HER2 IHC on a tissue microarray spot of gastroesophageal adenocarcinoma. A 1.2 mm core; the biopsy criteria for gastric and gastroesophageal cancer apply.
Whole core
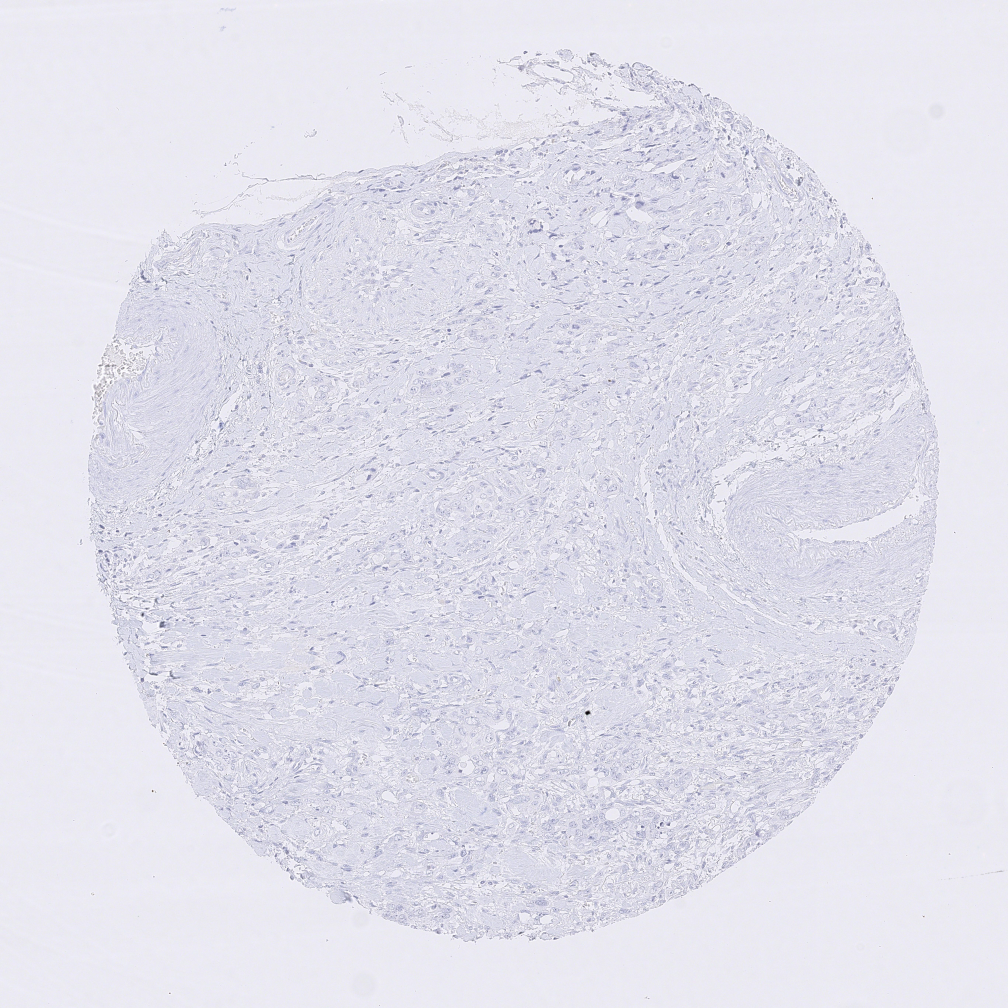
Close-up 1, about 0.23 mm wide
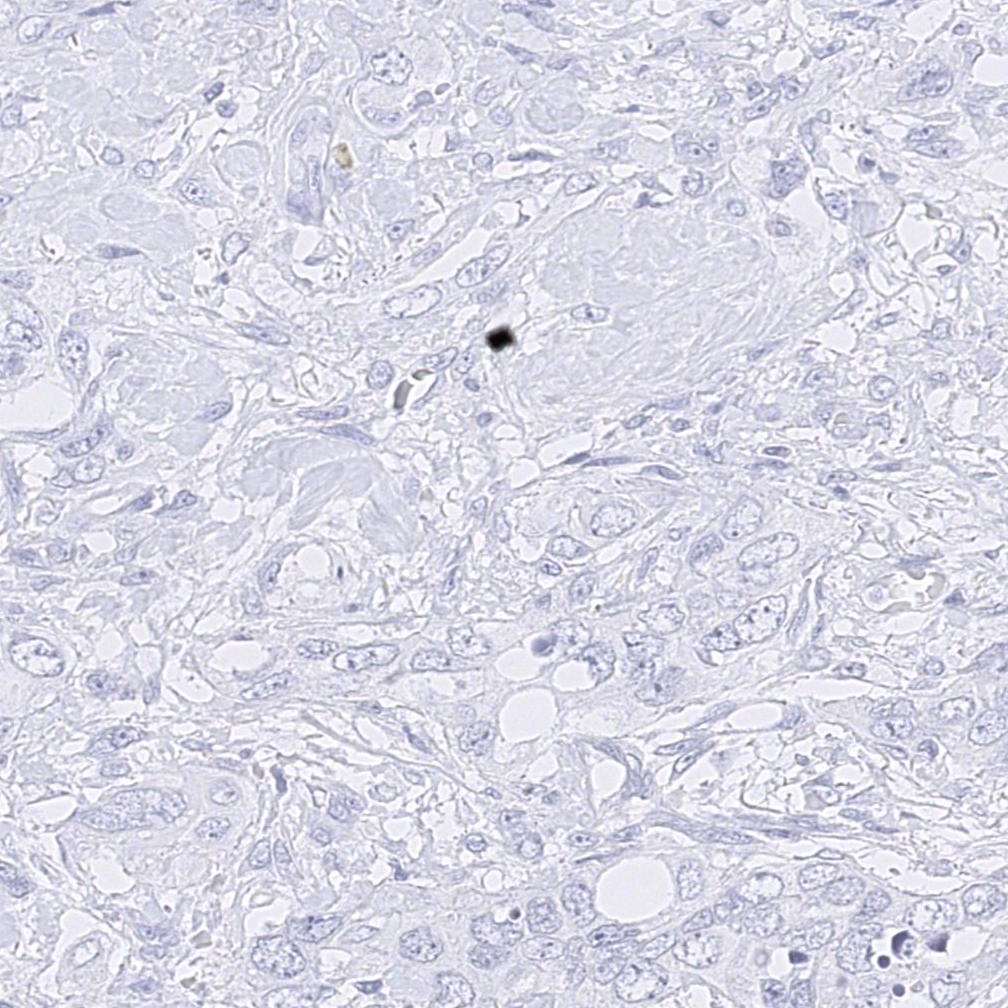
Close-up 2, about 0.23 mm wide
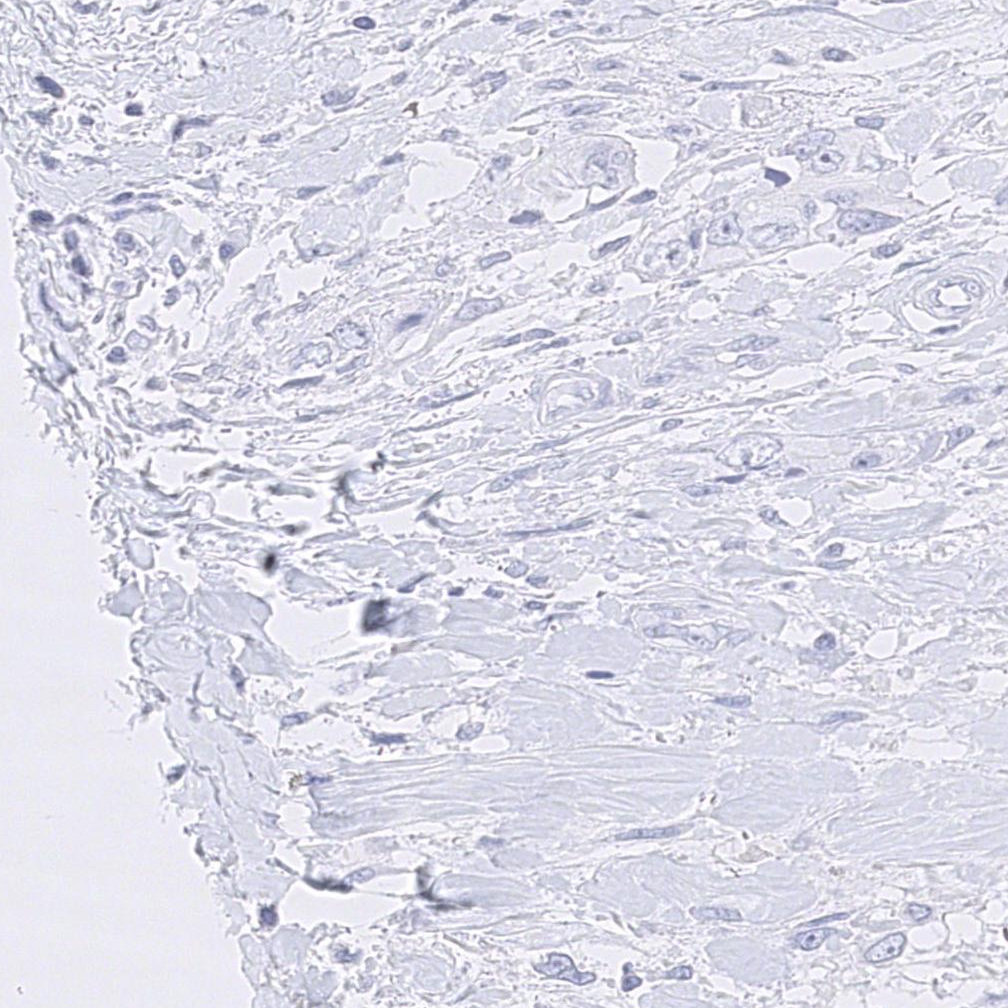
Score 0, which is negative.